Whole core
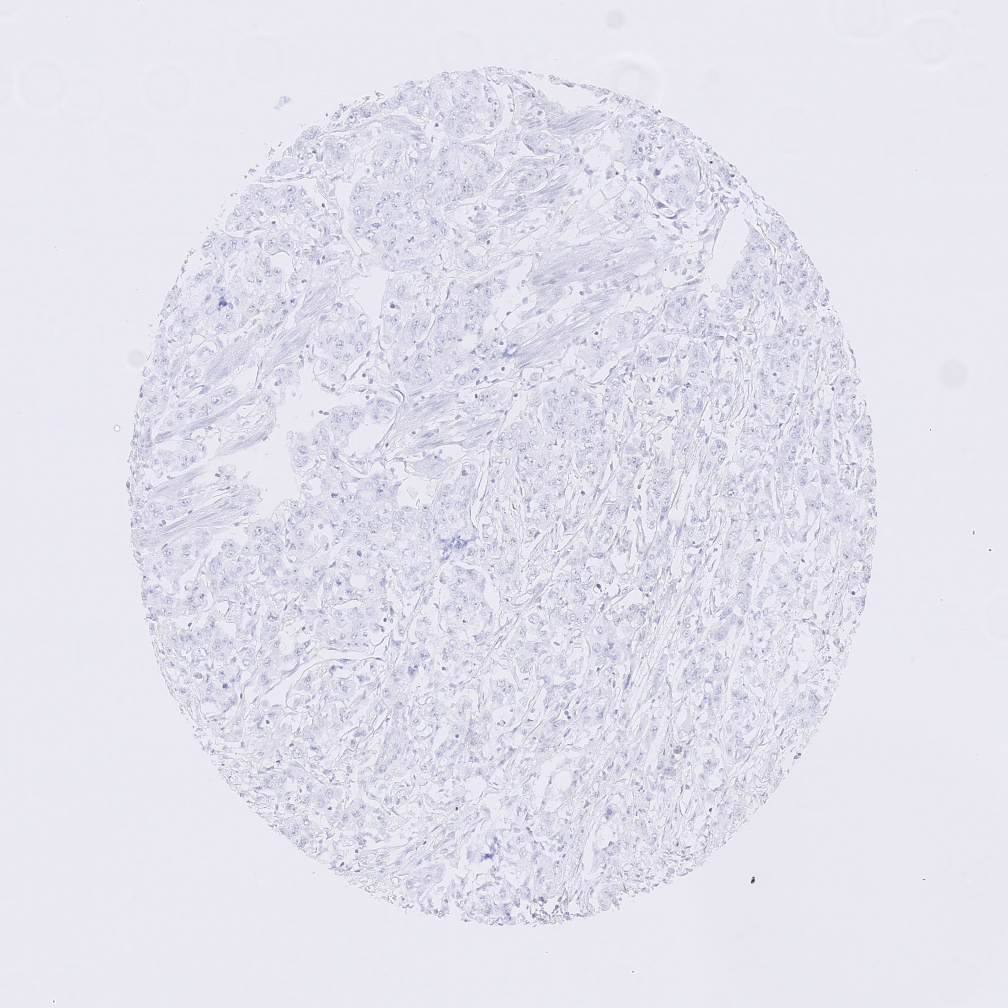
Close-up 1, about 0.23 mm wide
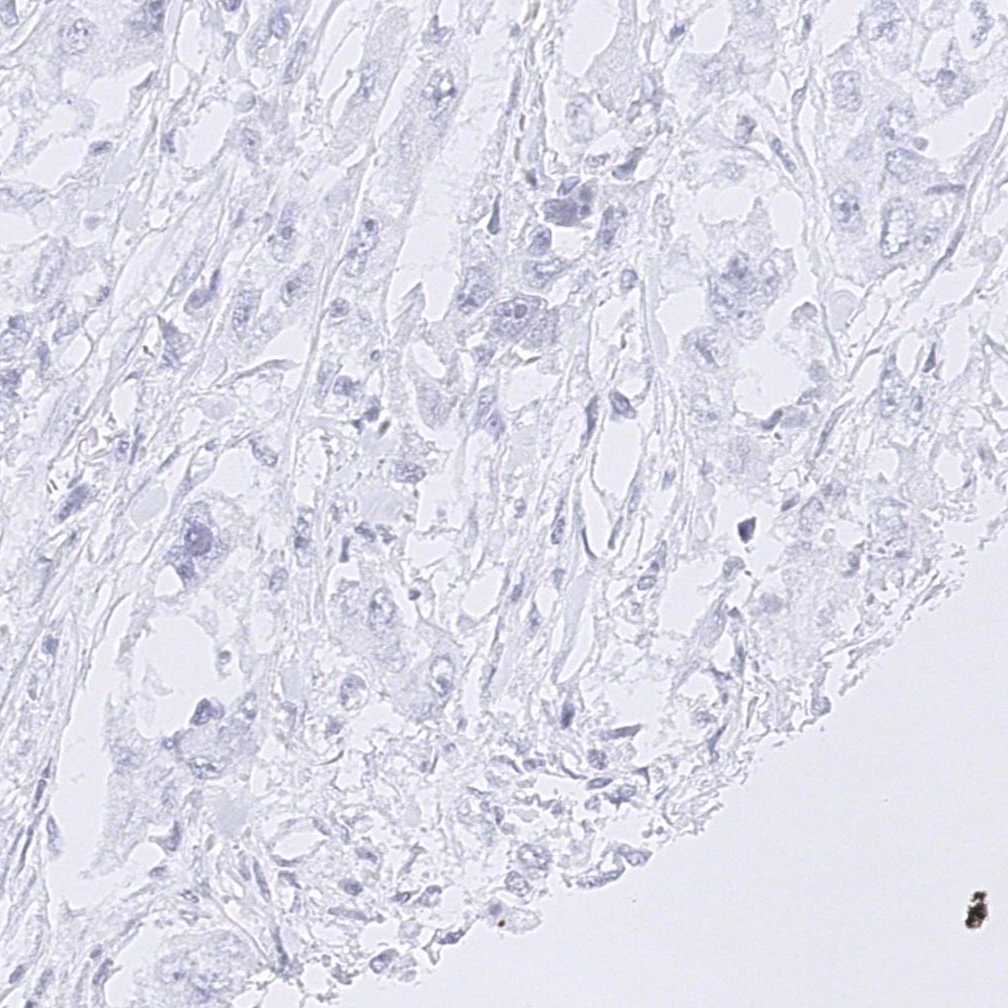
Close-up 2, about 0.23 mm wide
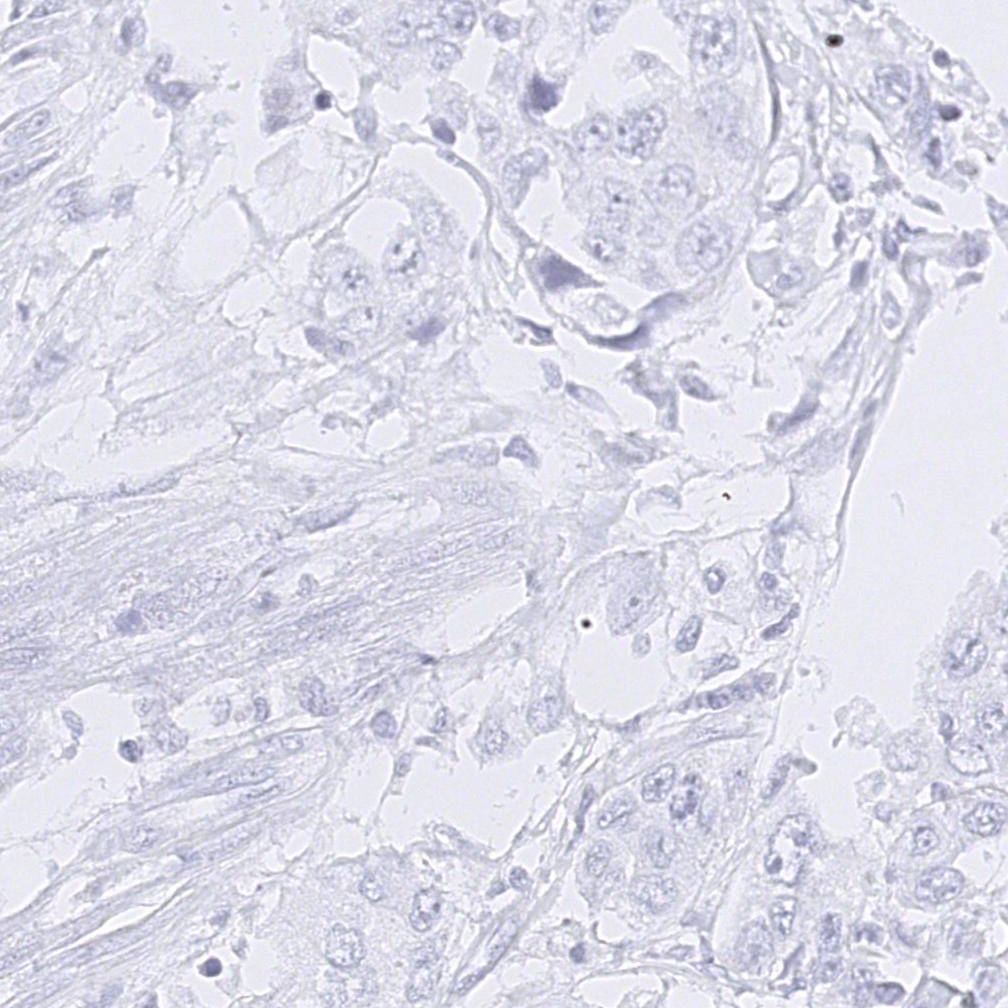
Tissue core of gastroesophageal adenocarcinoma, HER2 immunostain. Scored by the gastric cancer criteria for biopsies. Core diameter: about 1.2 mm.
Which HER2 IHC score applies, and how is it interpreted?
HER2 IHC score 0, negative.